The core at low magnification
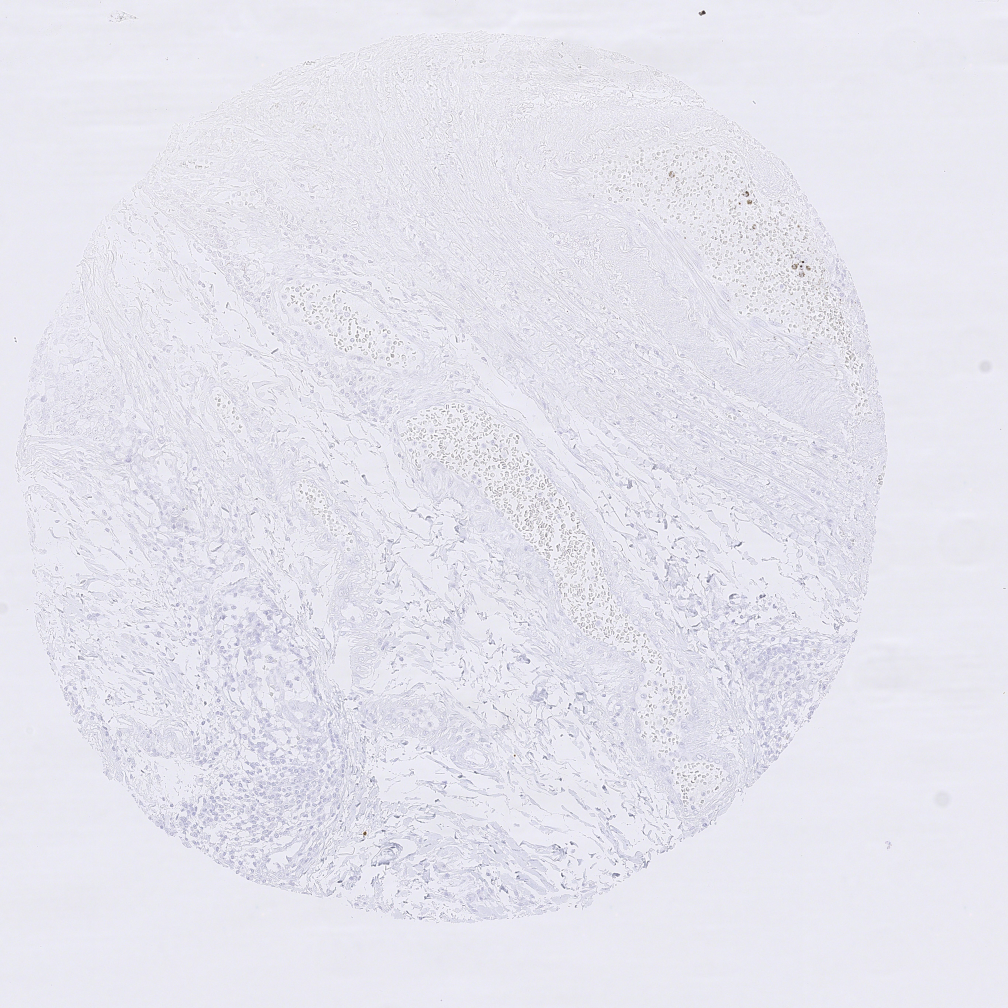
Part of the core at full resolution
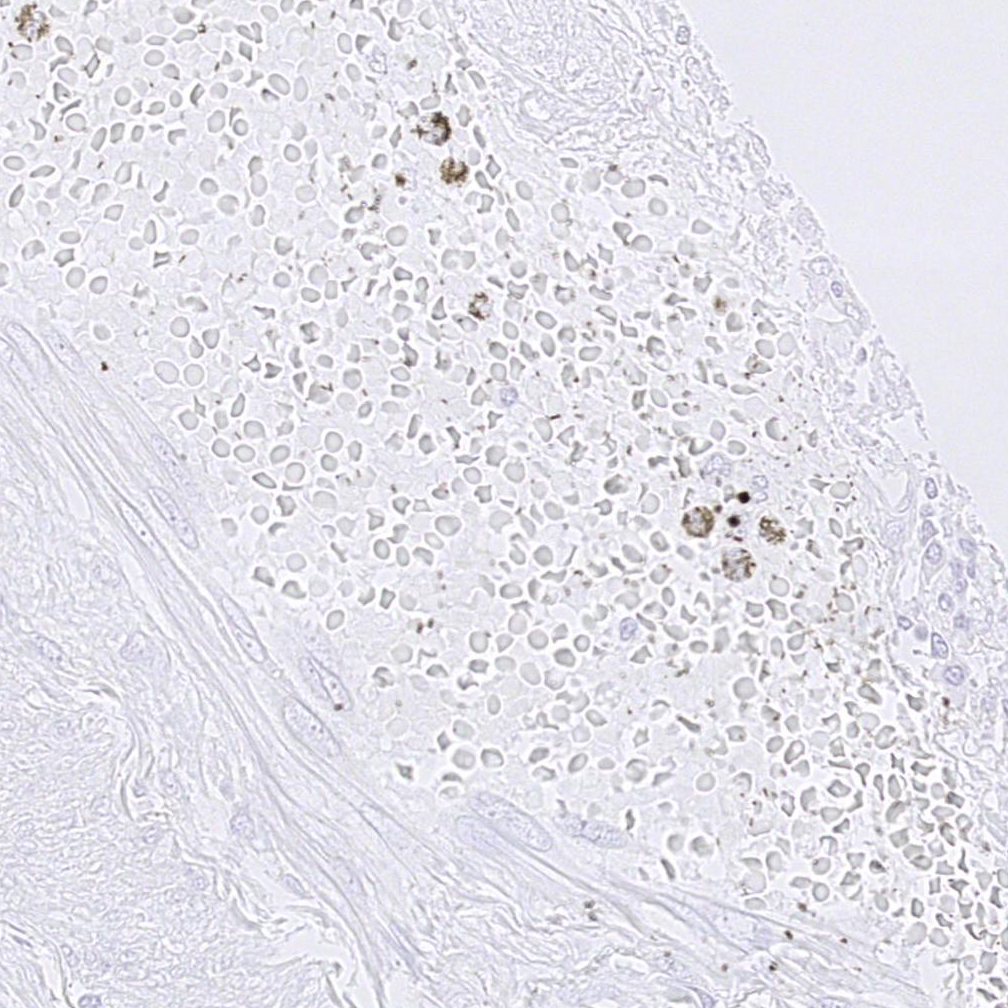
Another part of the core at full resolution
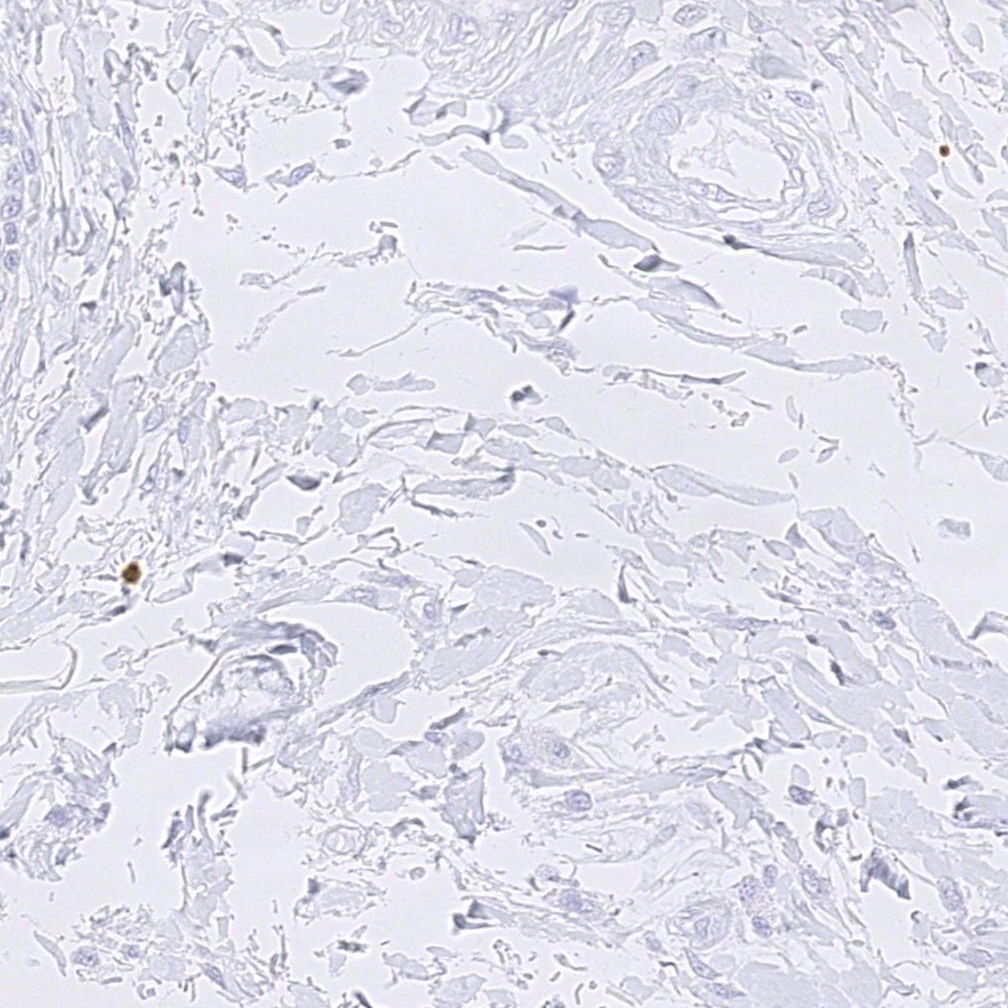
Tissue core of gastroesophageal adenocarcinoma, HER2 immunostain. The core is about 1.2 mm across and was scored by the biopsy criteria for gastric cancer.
Score 0, which is negative.